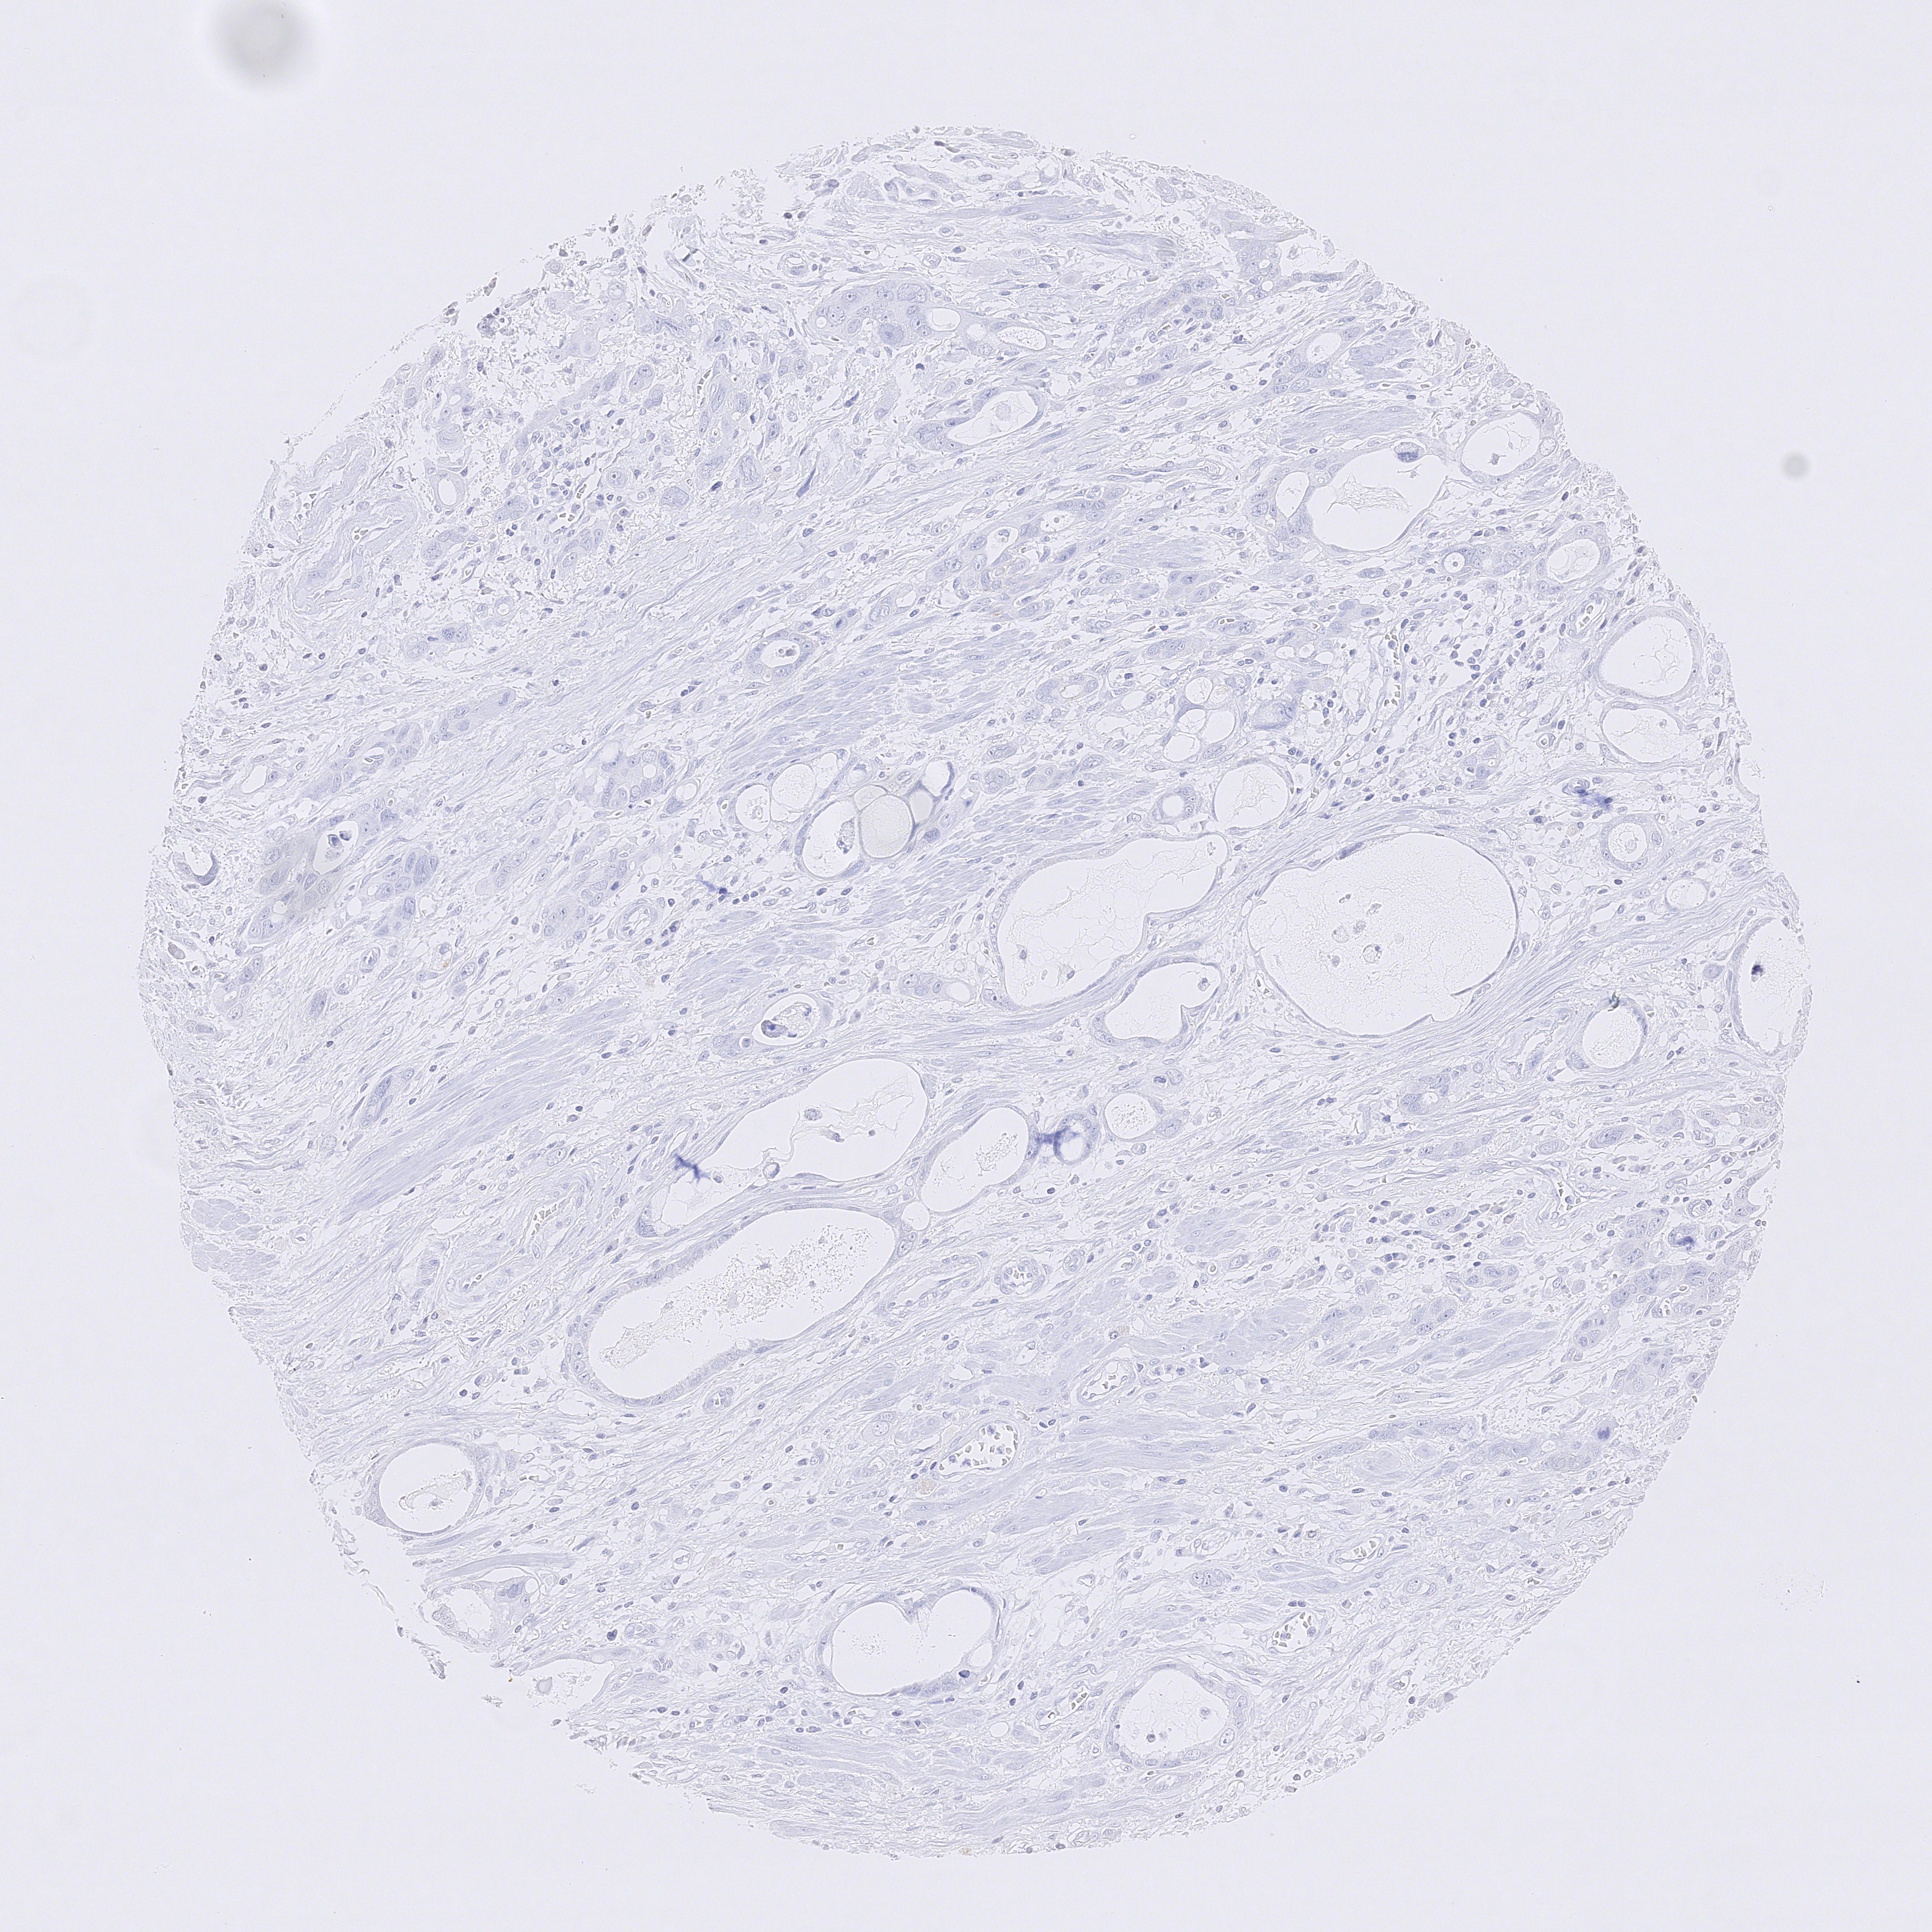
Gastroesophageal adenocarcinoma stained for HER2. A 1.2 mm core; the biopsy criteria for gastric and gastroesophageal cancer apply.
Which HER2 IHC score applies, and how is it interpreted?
Negative for HER2 by immunohistochemistry (score 0).